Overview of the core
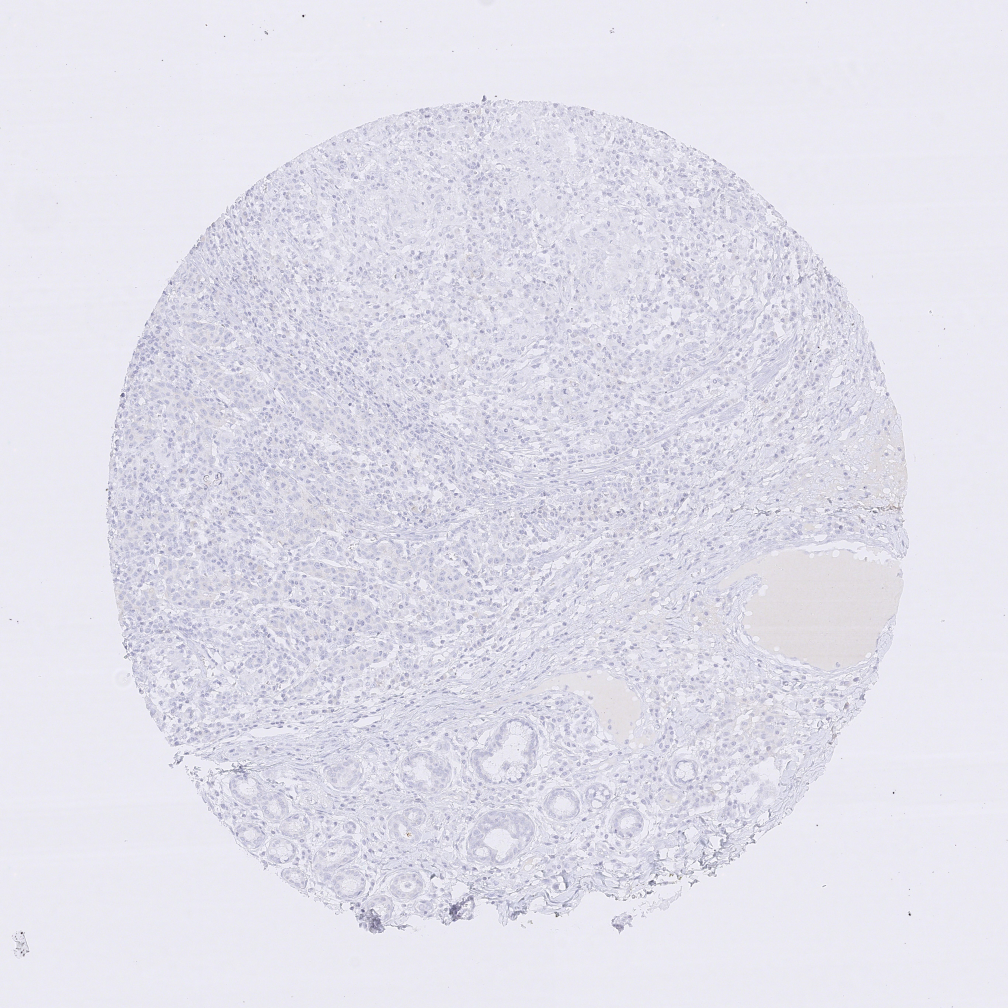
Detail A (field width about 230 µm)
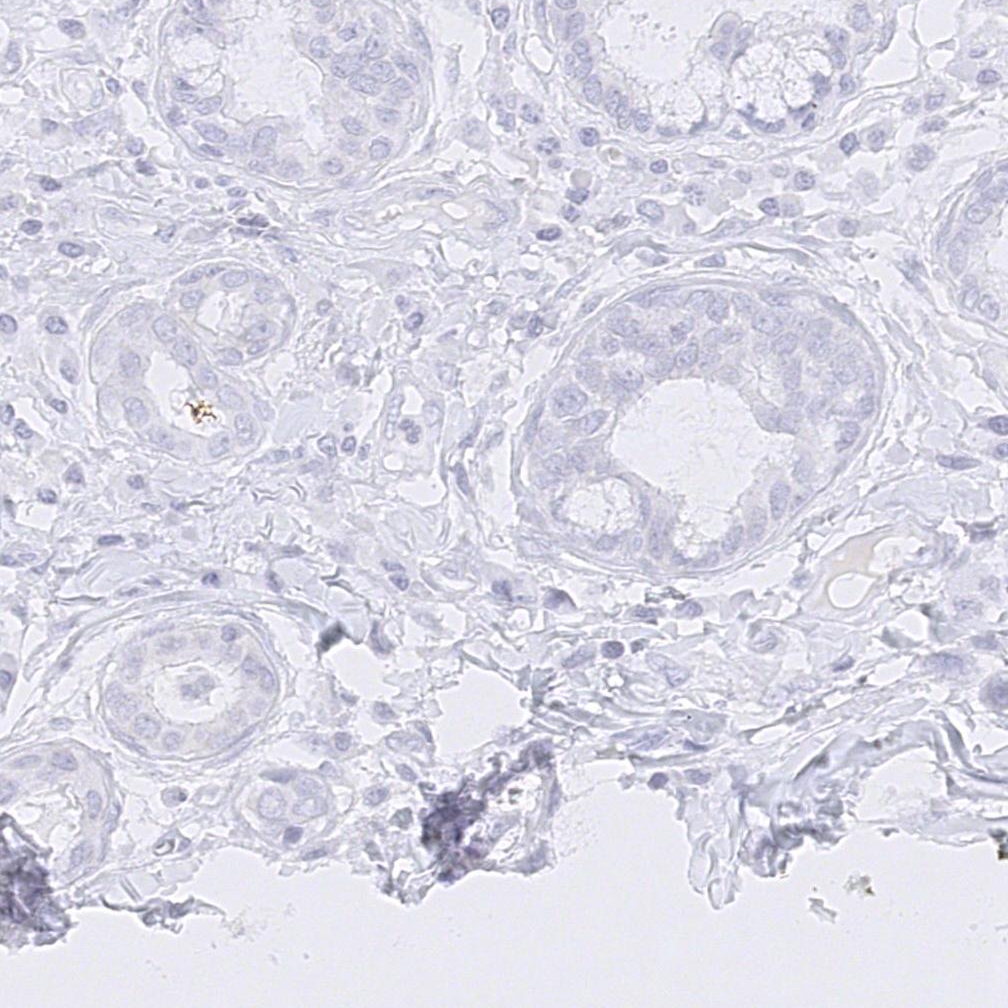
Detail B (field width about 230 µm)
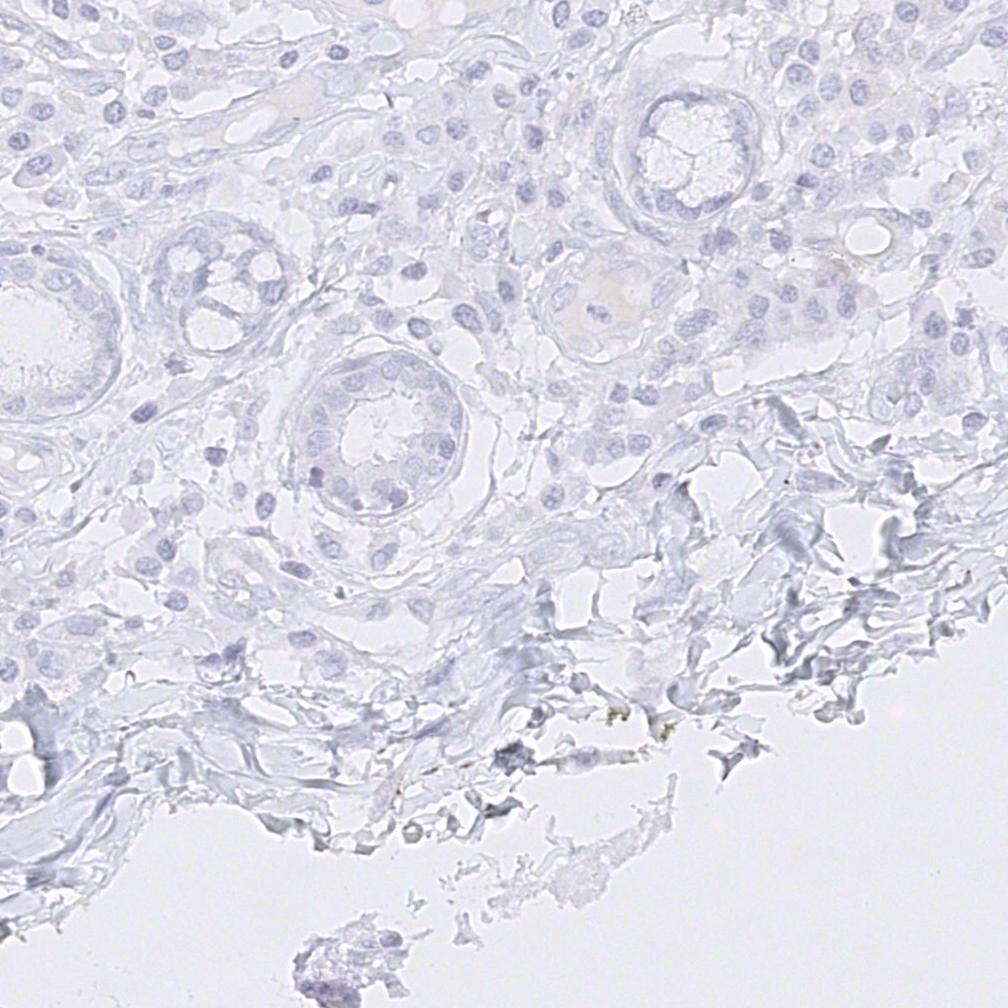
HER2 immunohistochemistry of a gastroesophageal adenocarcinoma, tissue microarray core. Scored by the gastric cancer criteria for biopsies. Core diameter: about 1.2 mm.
Score 0, which is negative.